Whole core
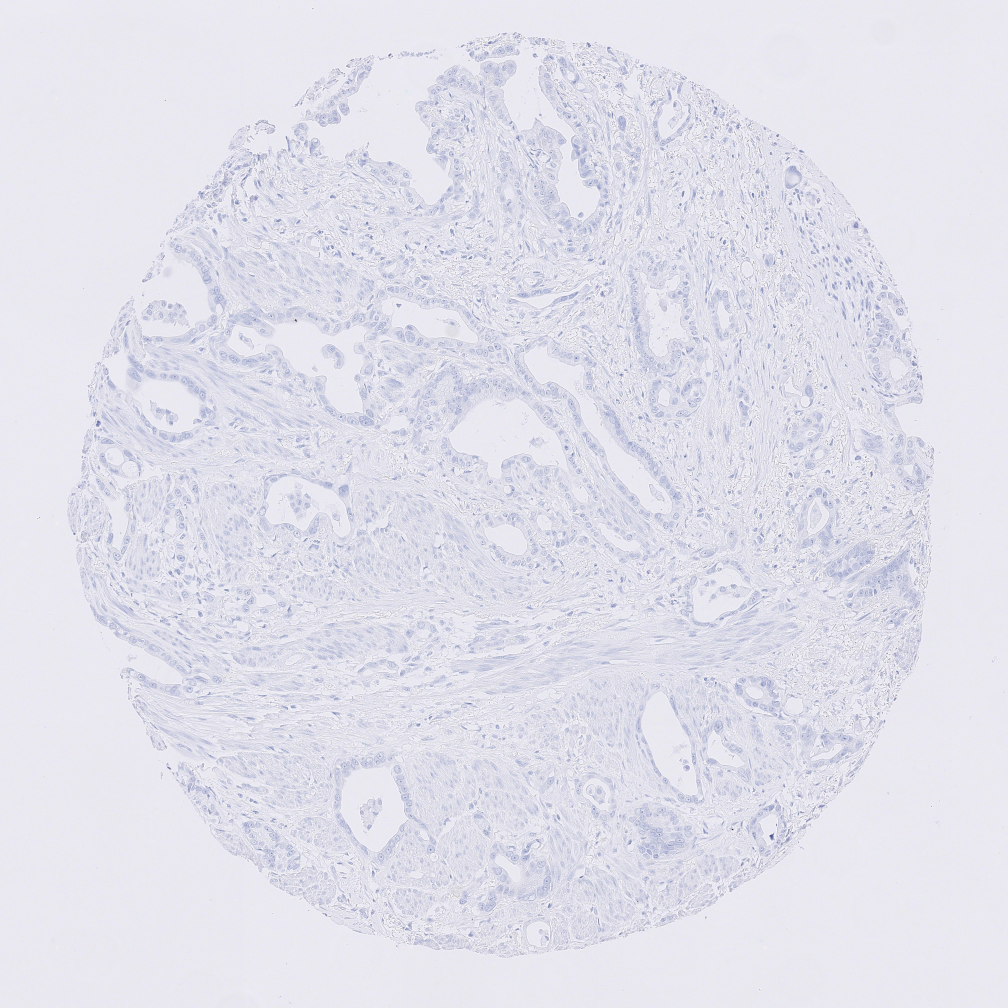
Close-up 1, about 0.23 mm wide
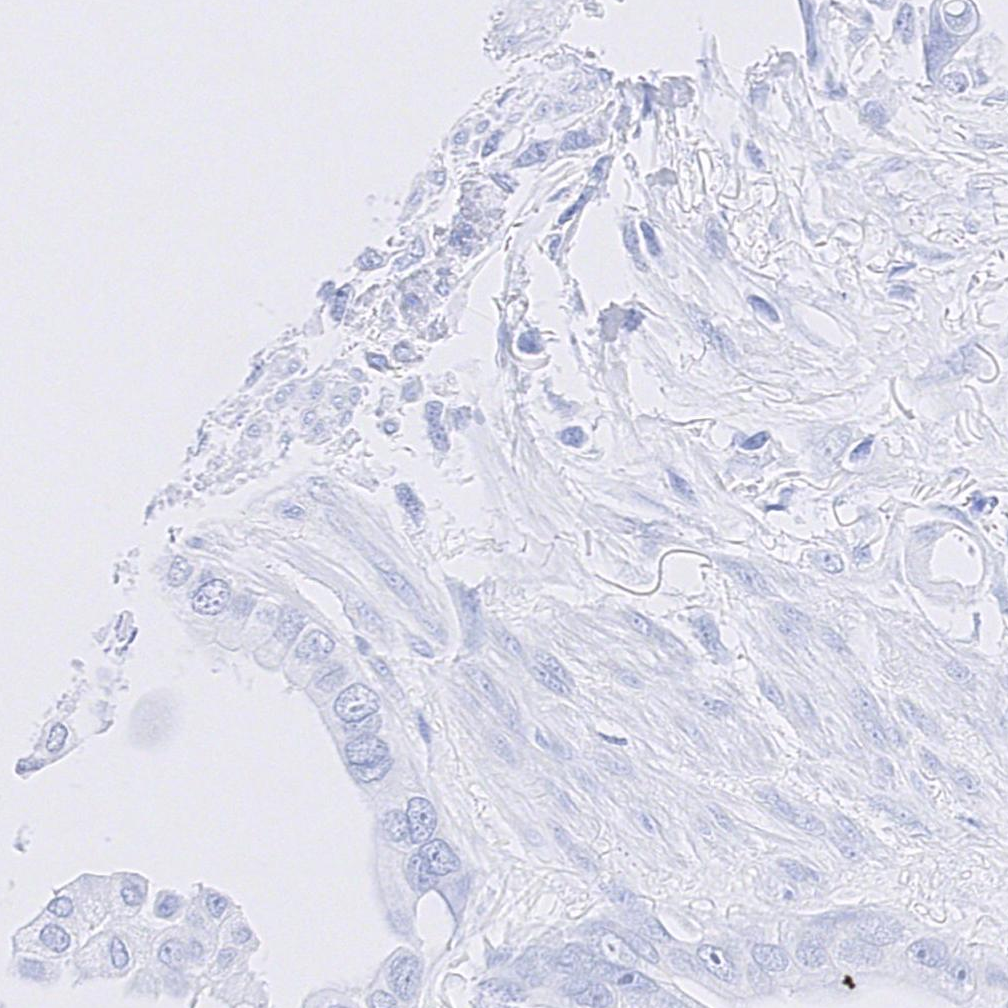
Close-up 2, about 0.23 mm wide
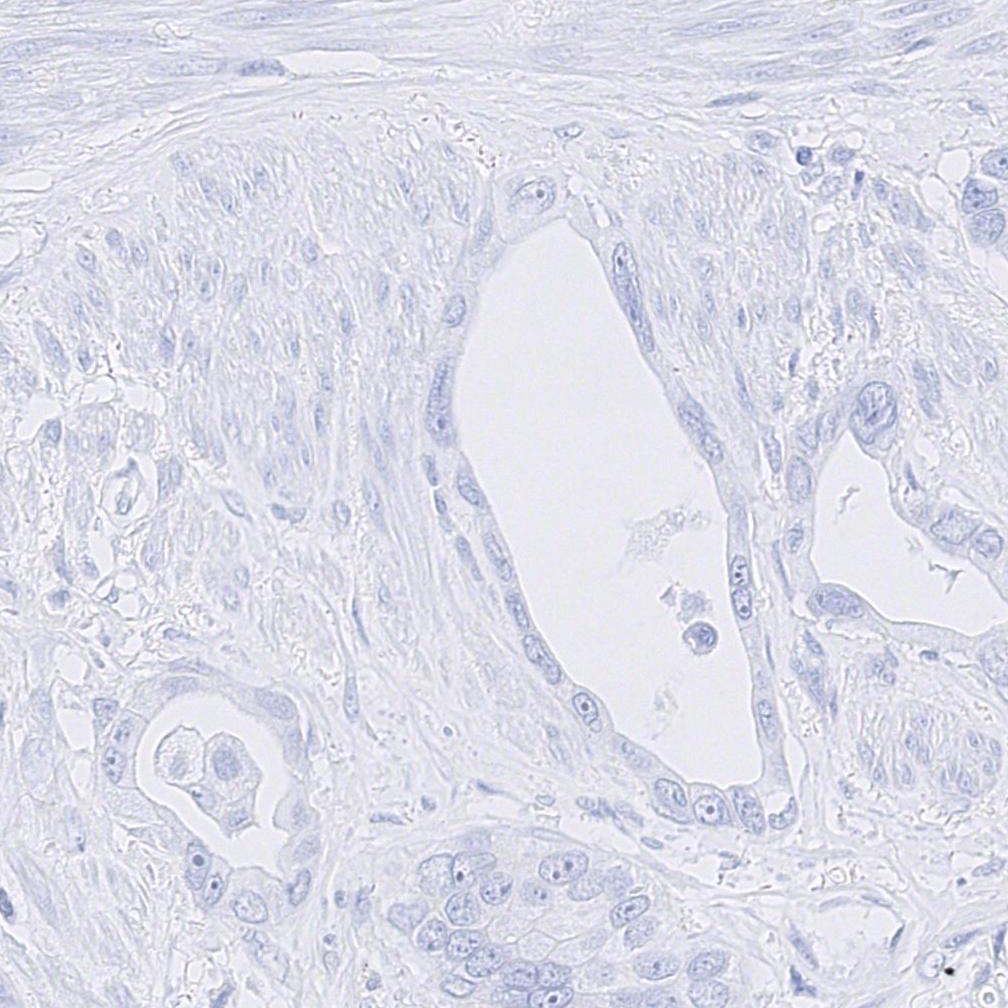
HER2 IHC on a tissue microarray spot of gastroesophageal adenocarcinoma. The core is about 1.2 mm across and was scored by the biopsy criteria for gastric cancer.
Score 0, which is negative.